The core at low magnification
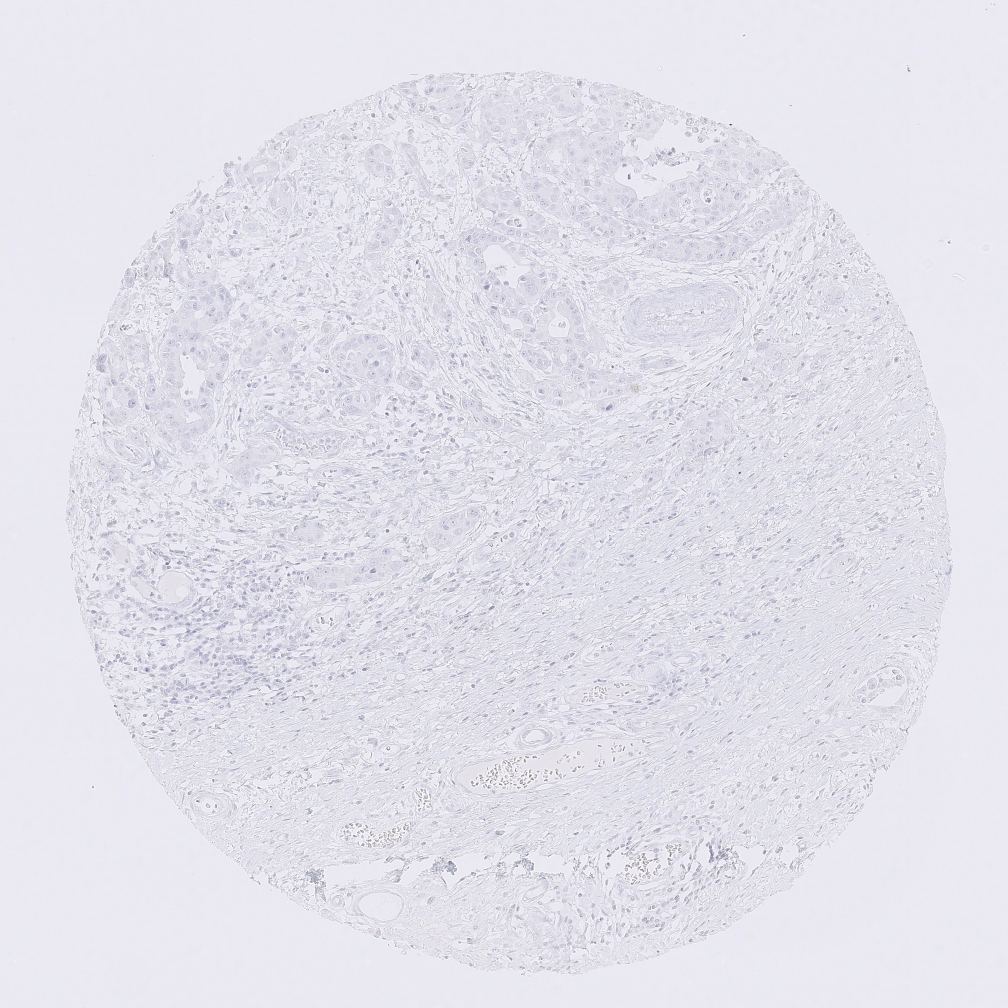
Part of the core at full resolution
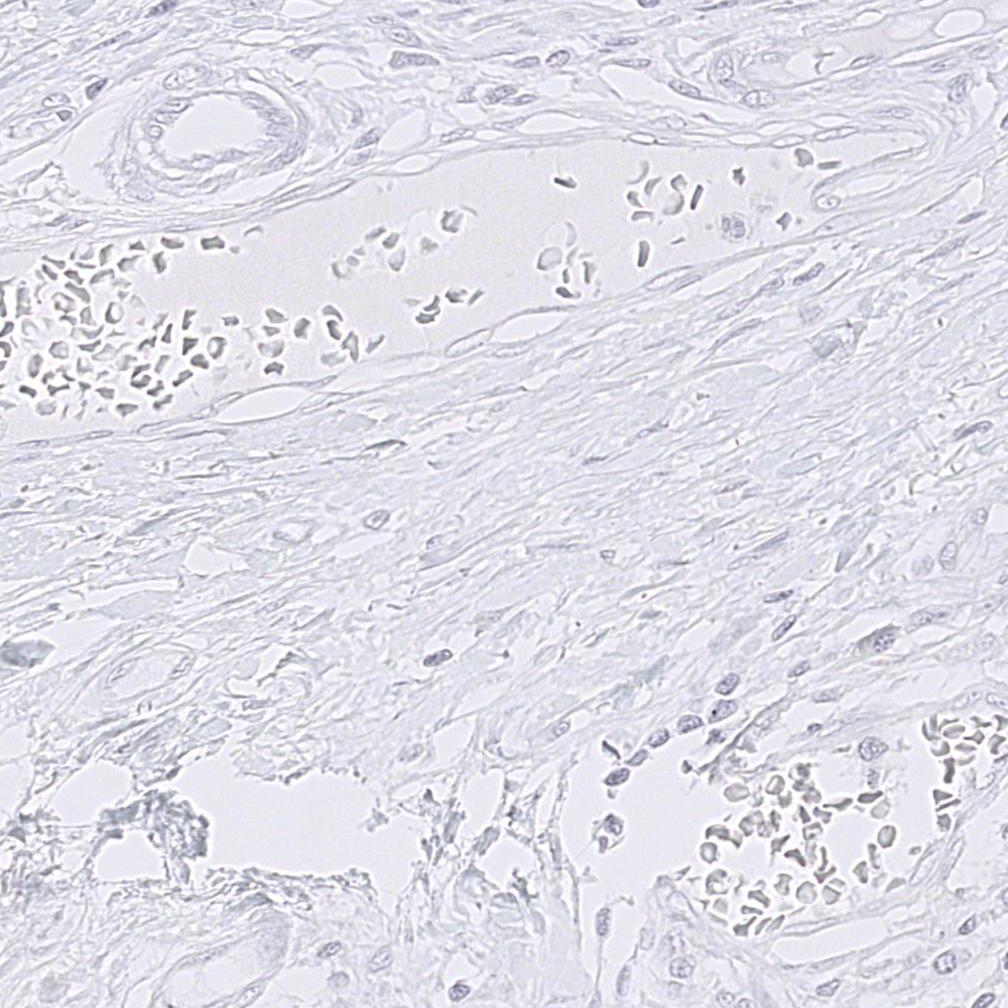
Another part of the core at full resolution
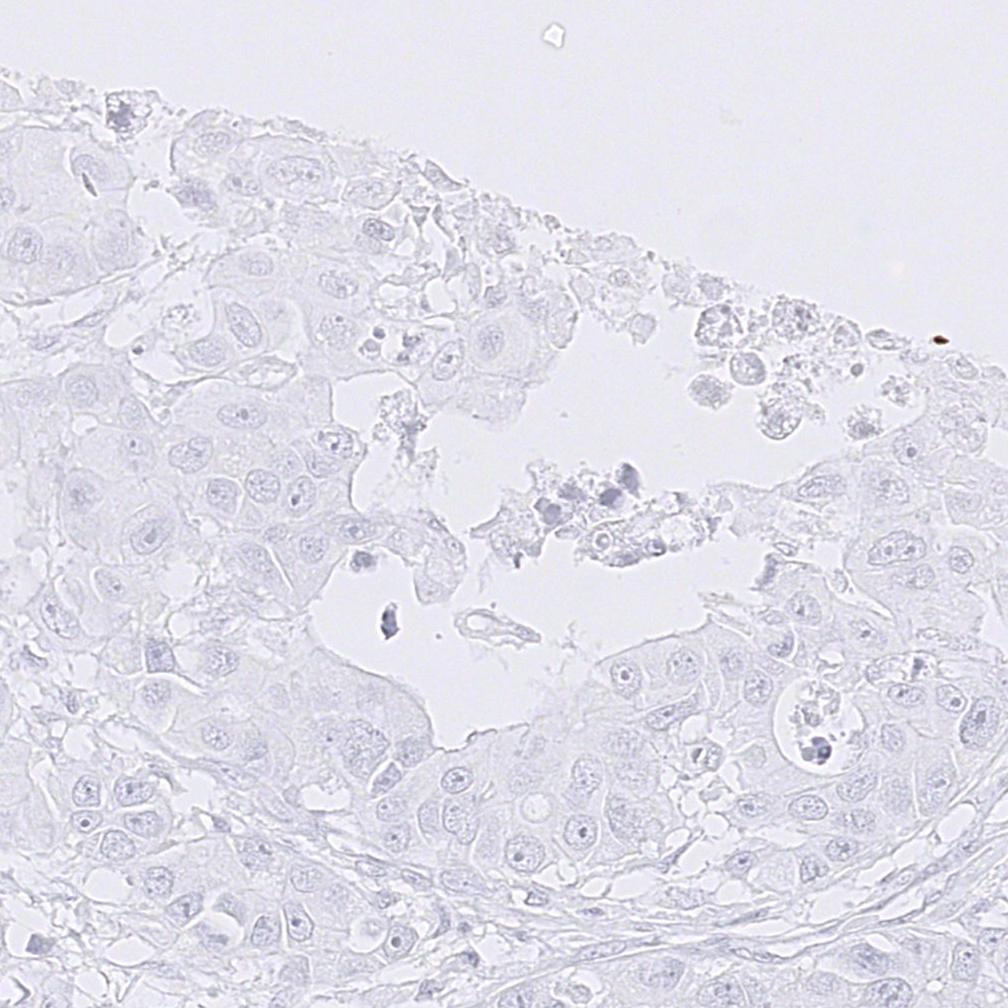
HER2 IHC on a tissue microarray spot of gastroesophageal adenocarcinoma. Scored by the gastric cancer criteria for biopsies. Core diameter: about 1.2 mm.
HER2 score 0, negative.